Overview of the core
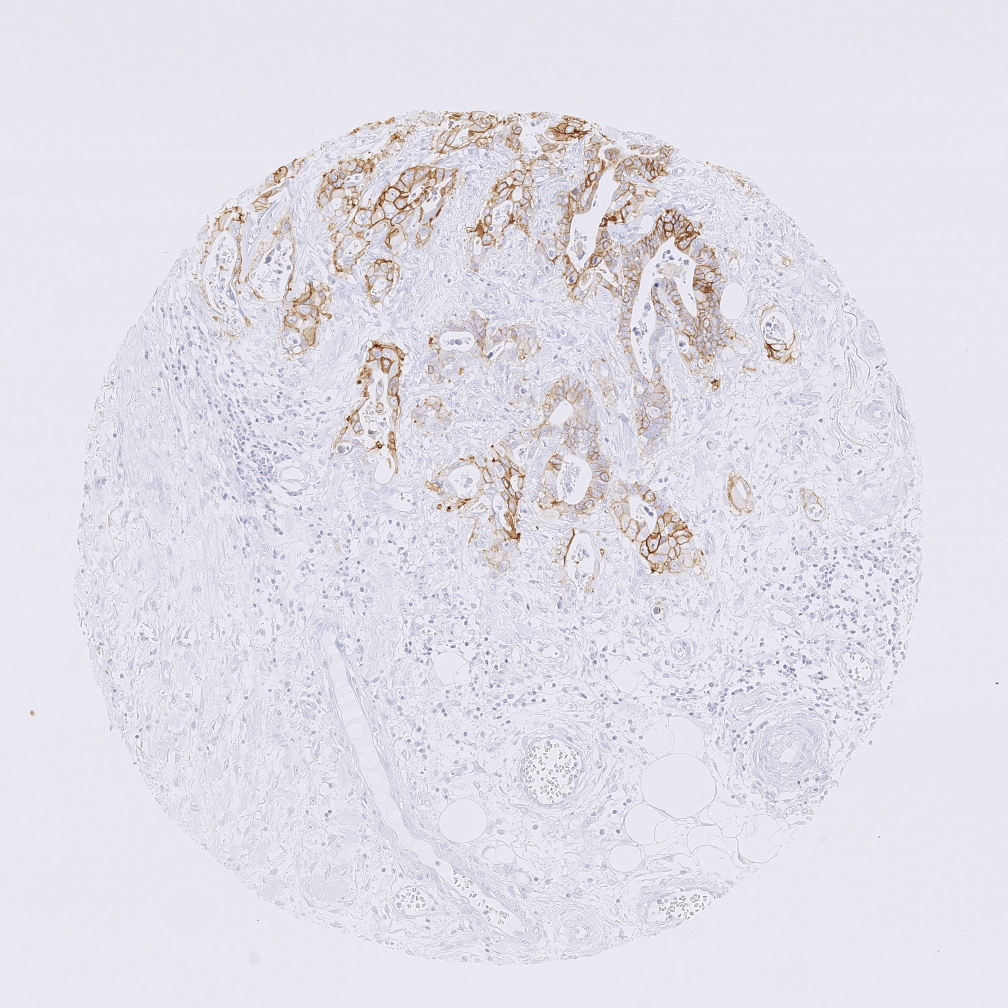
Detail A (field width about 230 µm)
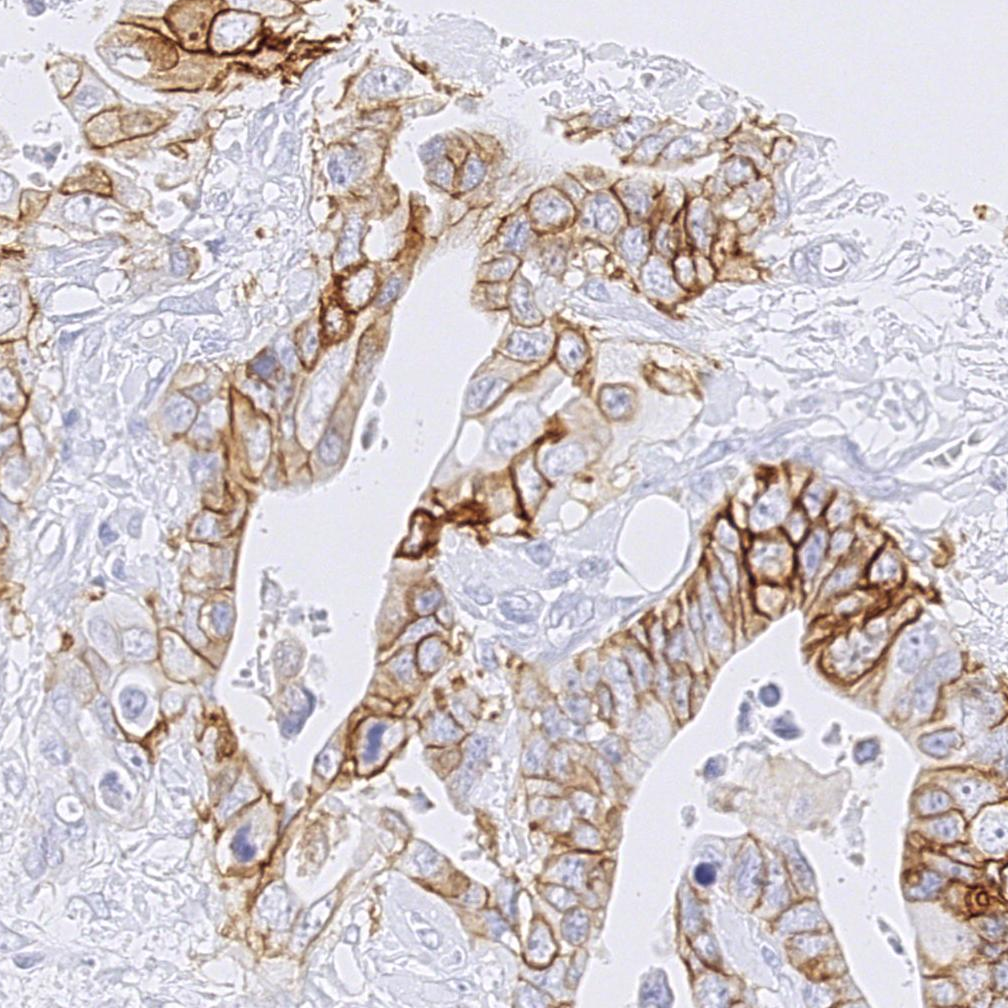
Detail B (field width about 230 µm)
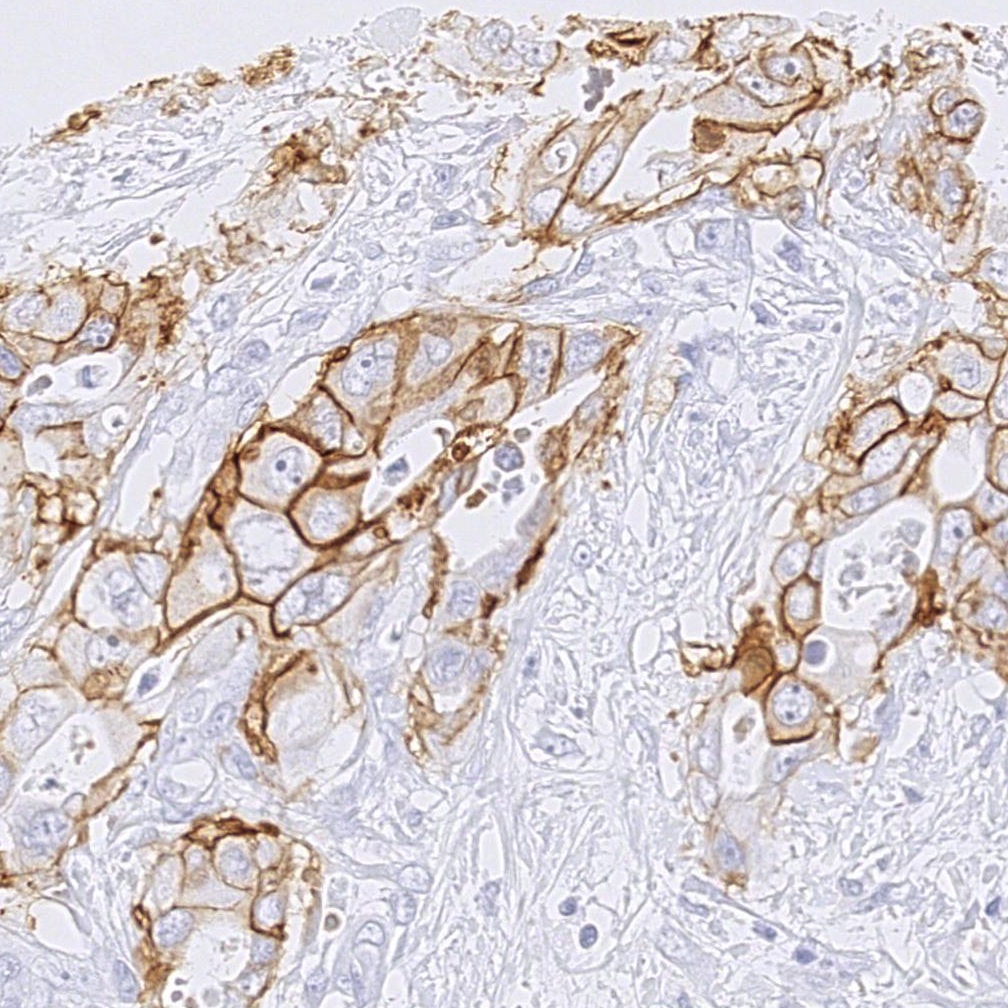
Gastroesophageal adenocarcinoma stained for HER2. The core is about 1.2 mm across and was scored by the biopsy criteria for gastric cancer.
IHC score: 2+
Interpretation: equivocal. In situ hybridization is needed.
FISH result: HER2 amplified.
IHC 2+ with this result gives a final HER2 status of positive.